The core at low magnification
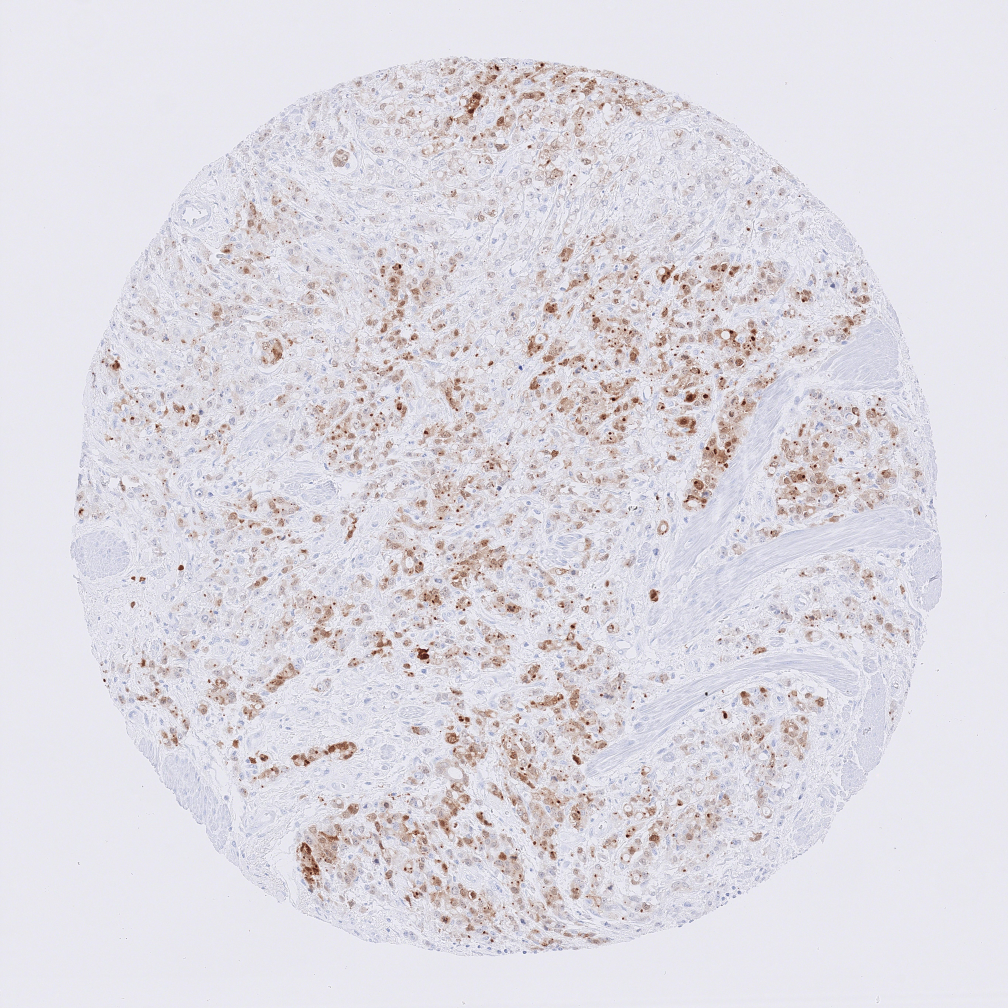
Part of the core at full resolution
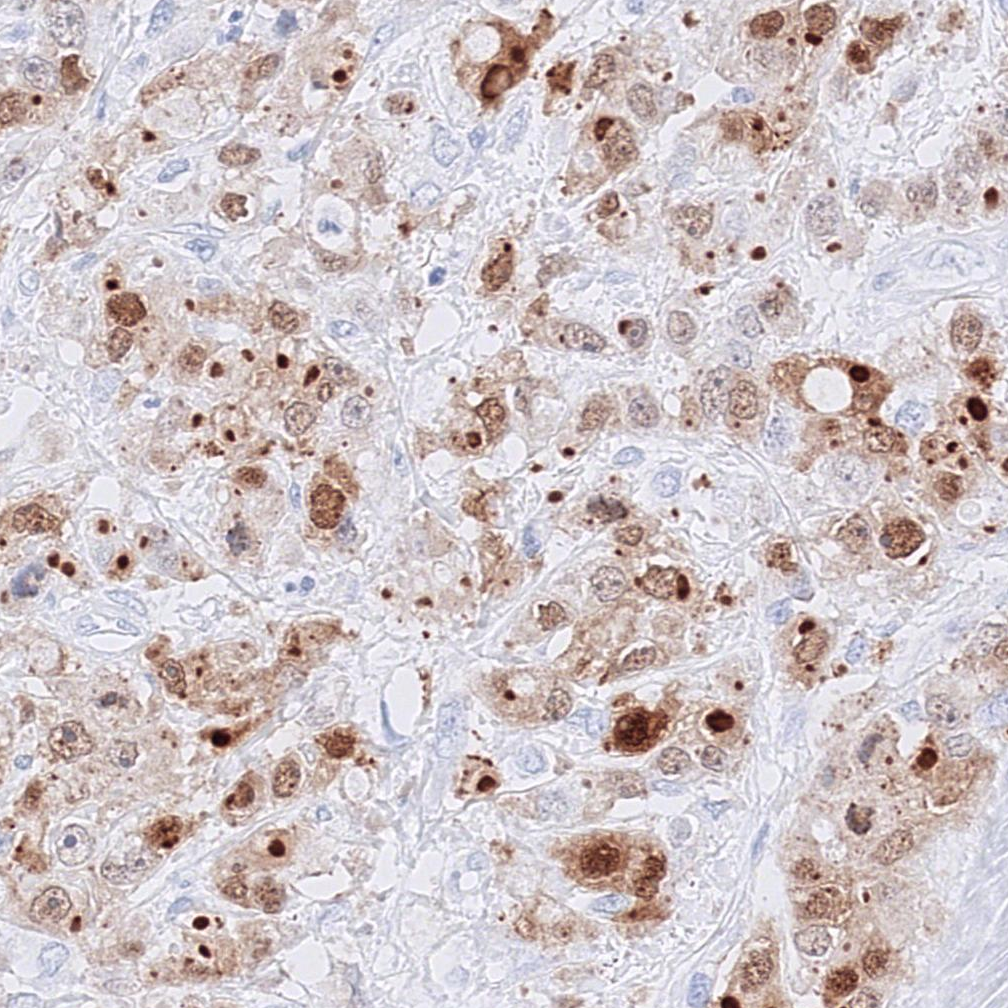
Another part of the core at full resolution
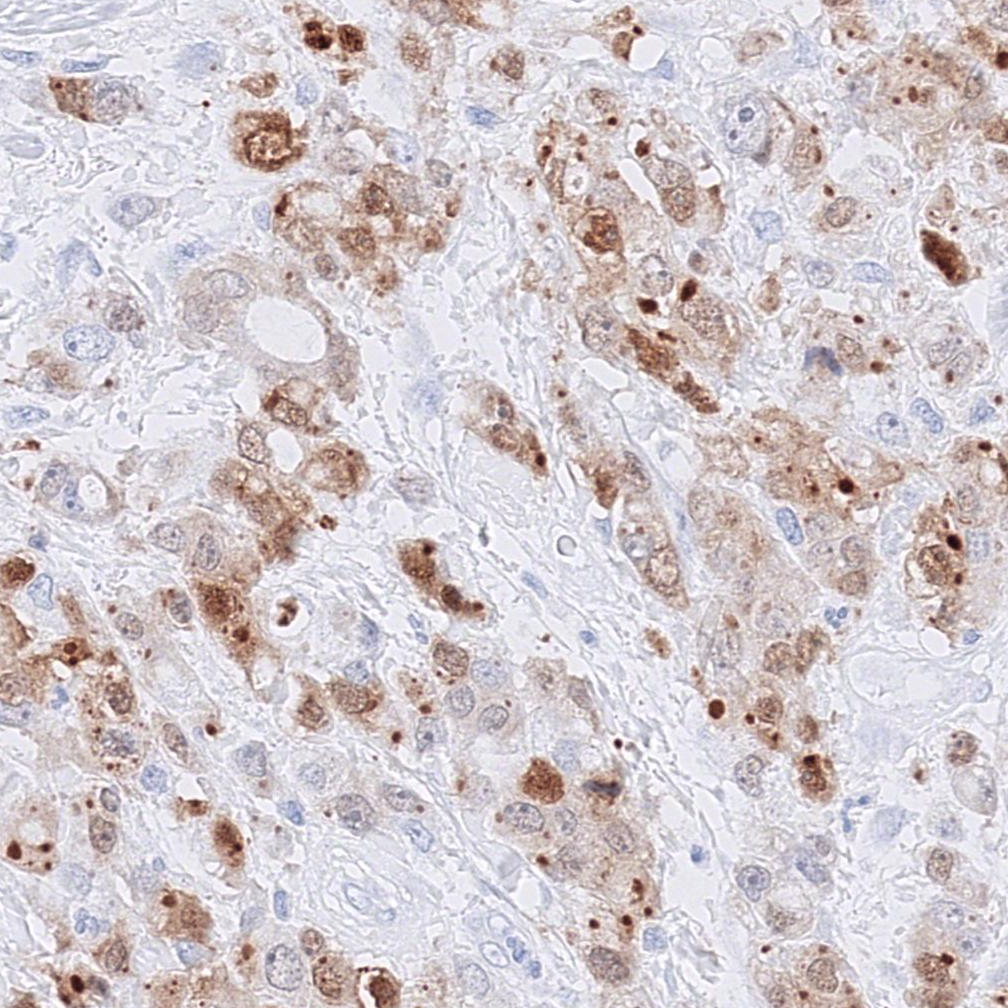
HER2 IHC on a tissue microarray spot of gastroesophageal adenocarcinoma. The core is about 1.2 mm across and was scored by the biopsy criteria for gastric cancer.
Negative for HER2 by immunohistochemistry (score 1+).